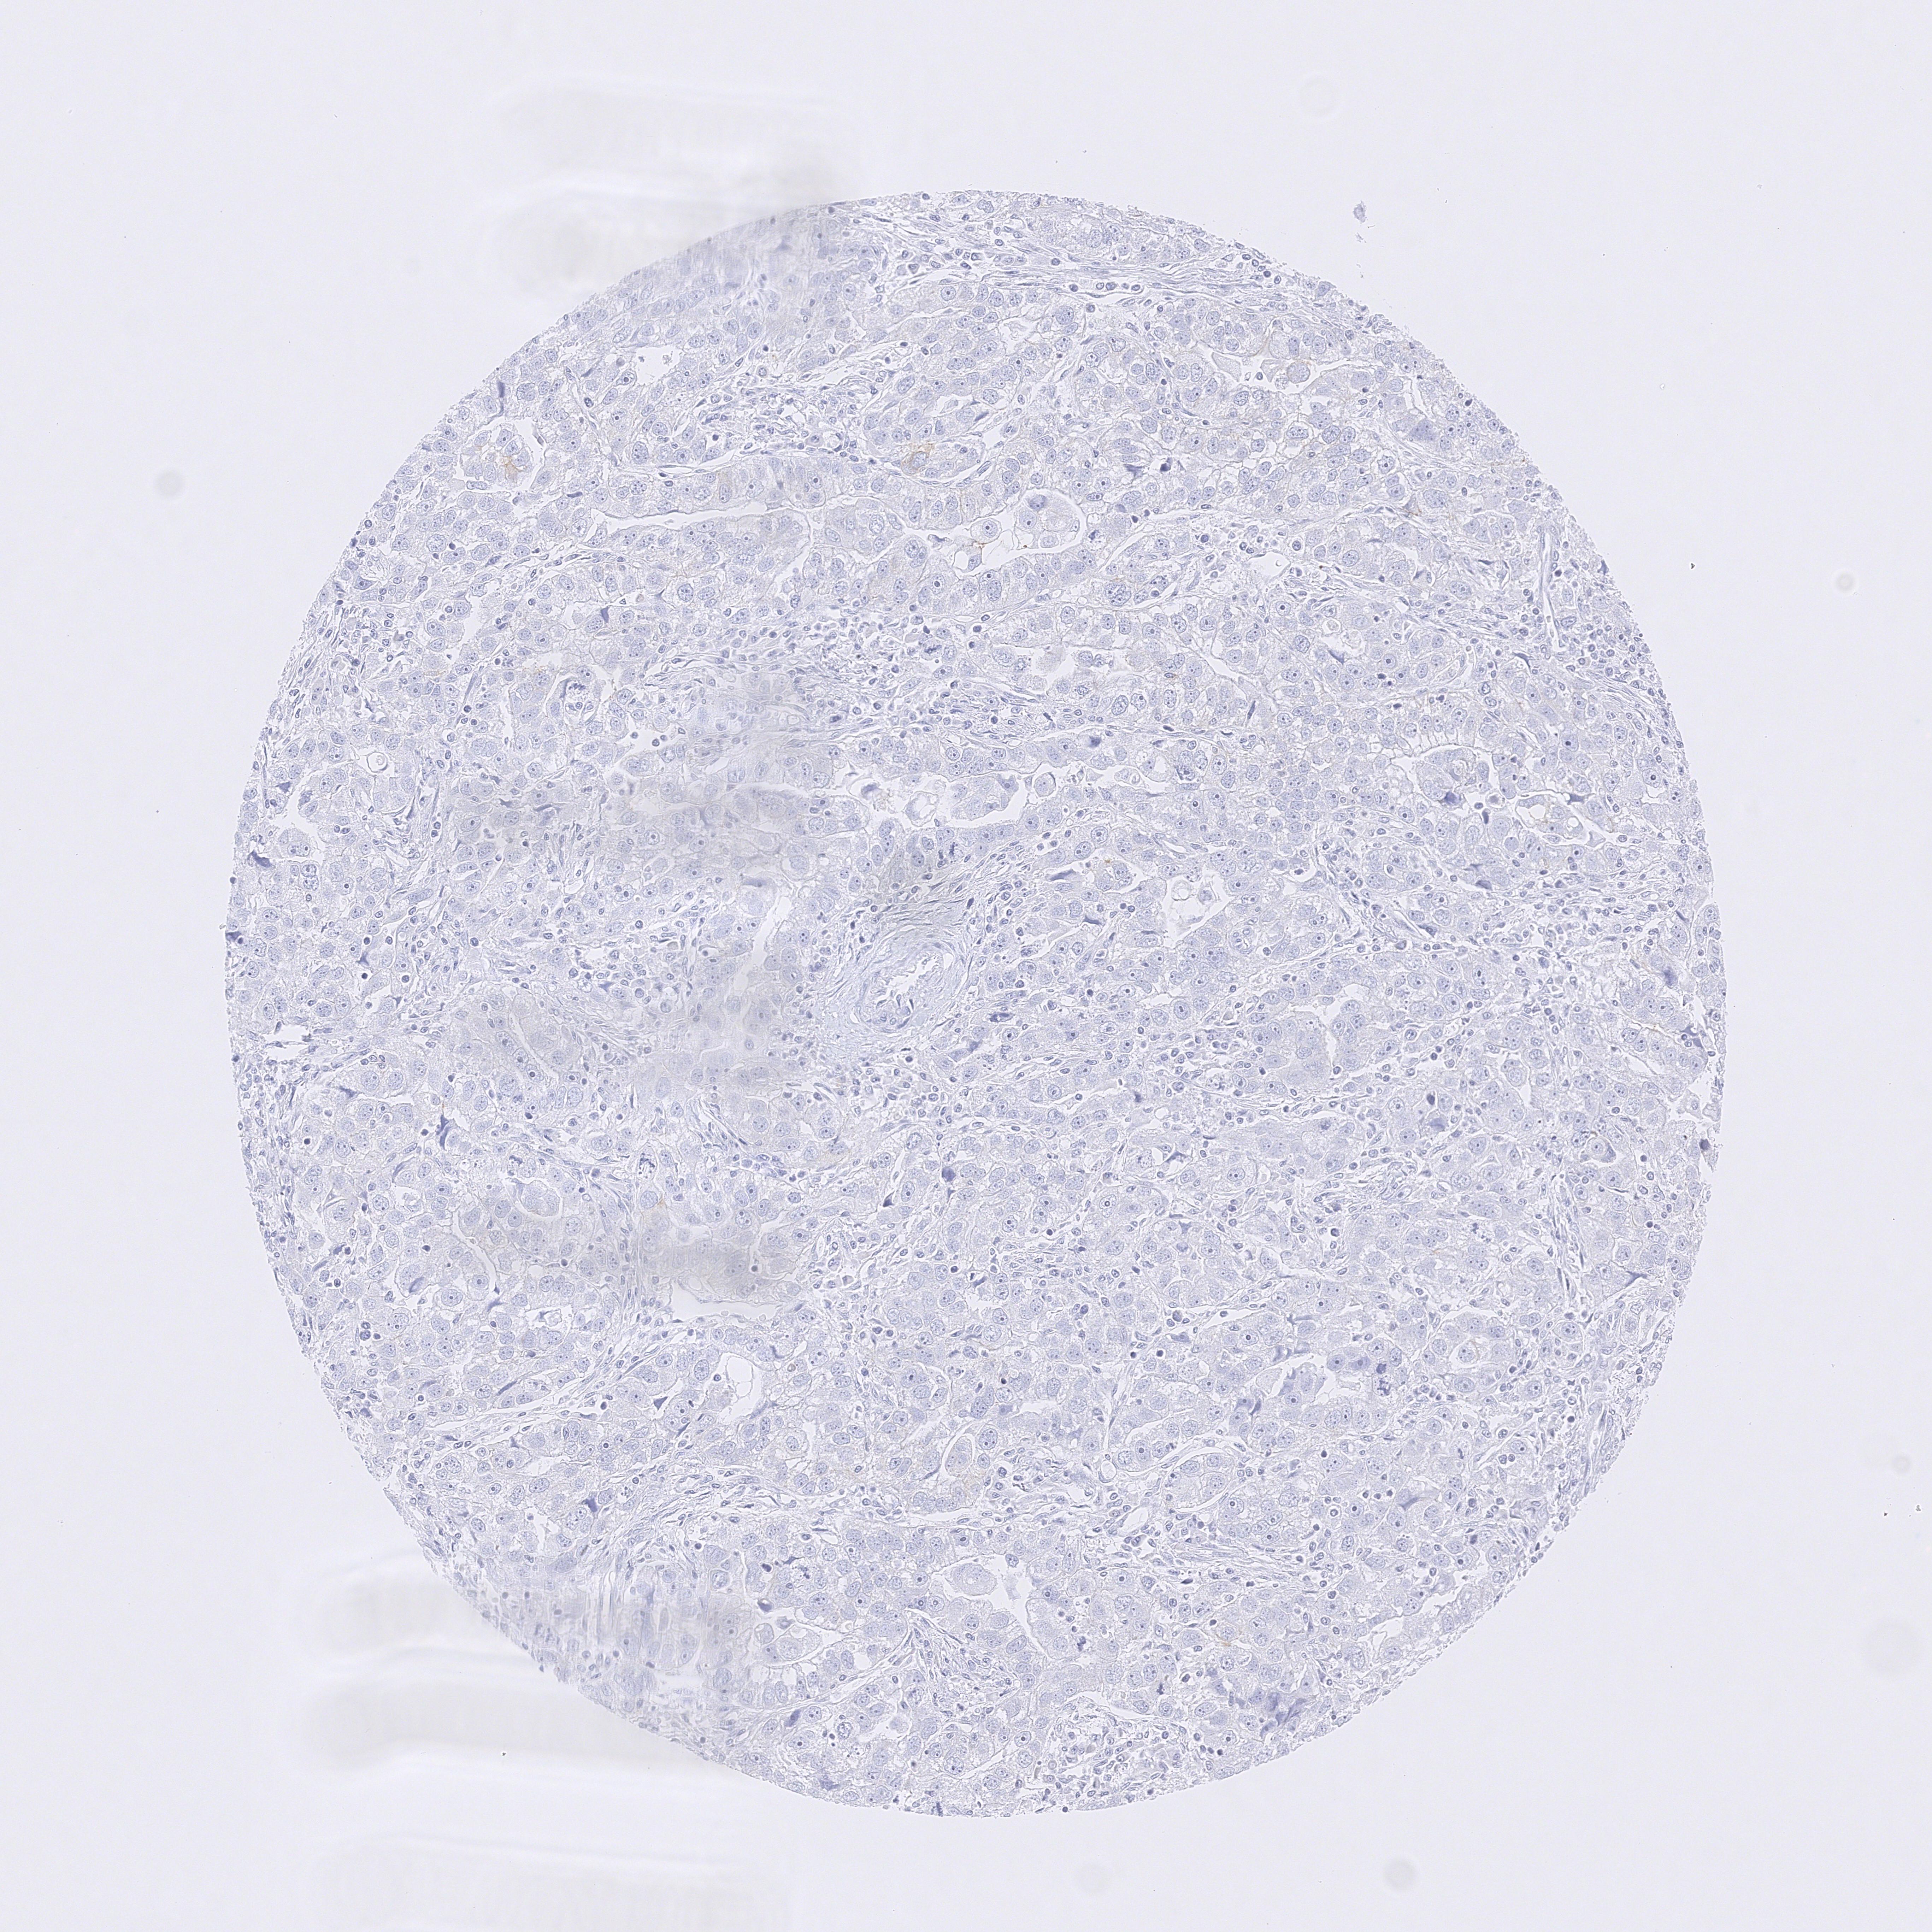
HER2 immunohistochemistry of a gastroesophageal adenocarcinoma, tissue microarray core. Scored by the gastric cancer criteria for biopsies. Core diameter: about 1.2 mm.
HER2 IHC score 0, negative.